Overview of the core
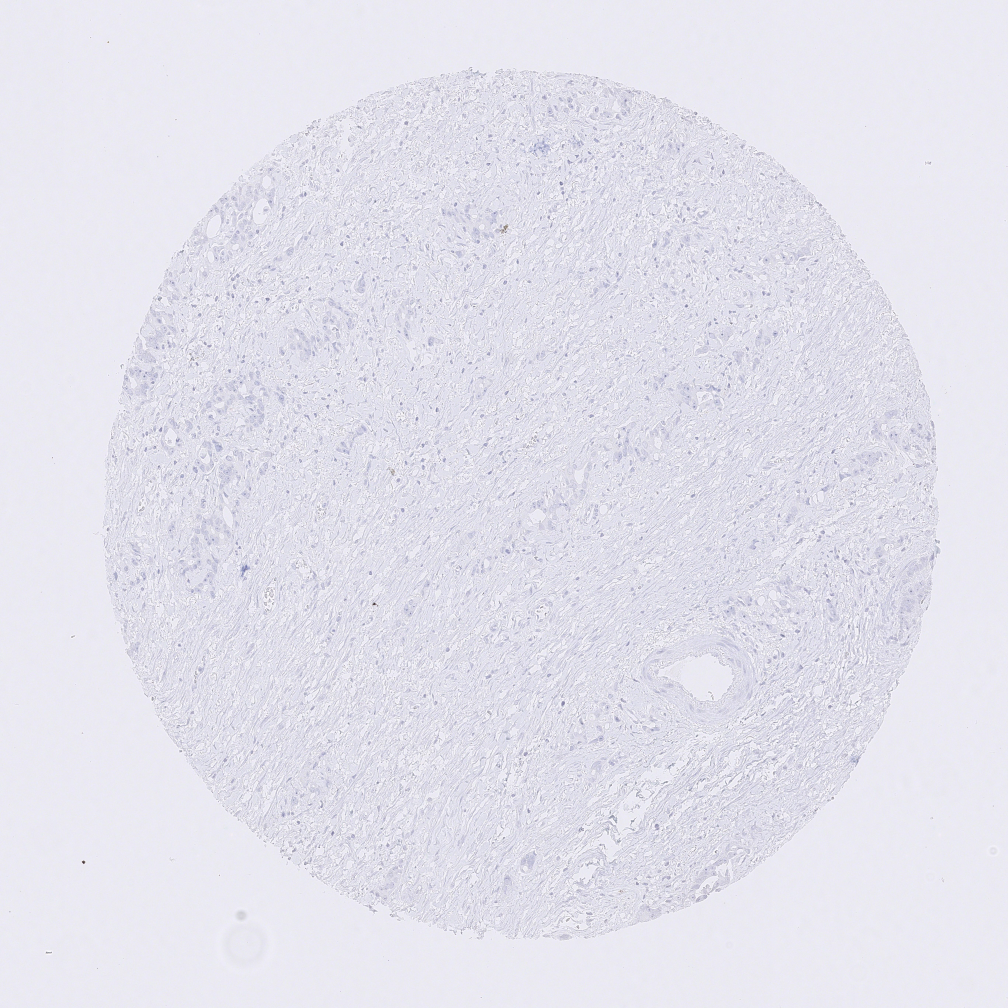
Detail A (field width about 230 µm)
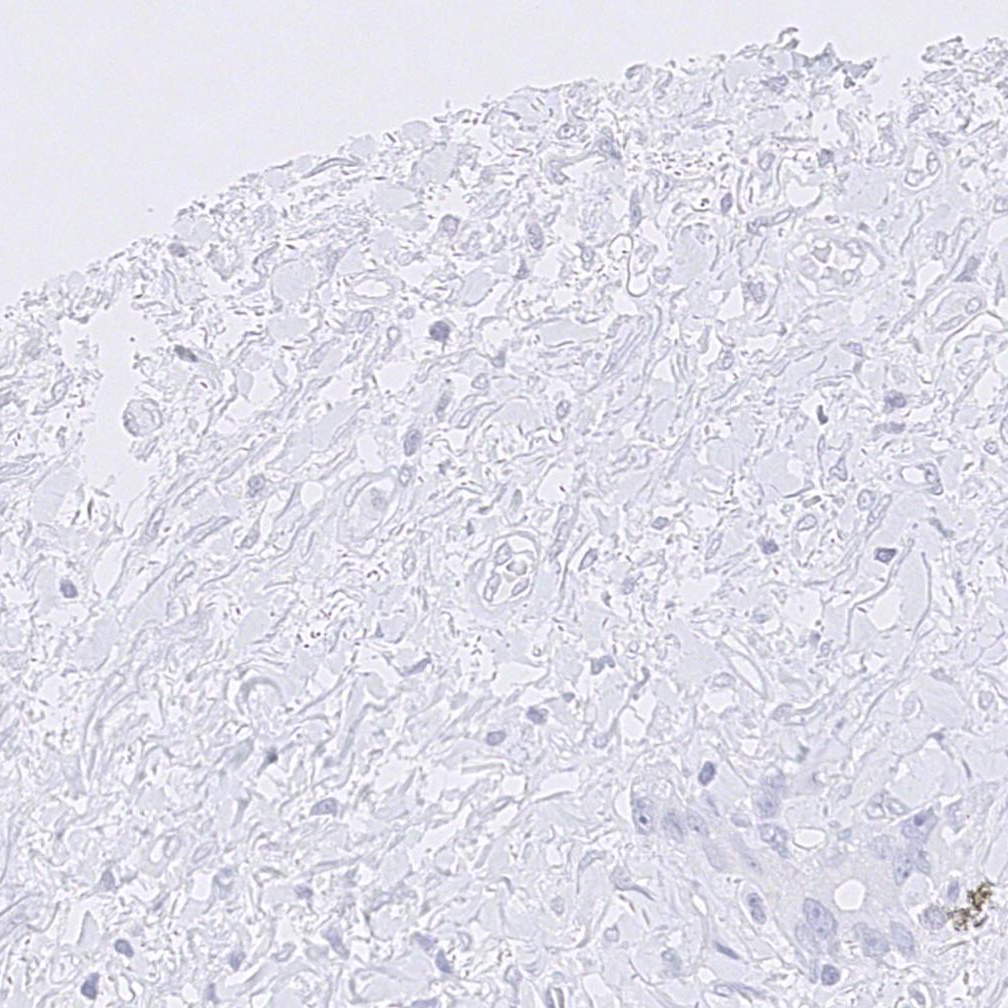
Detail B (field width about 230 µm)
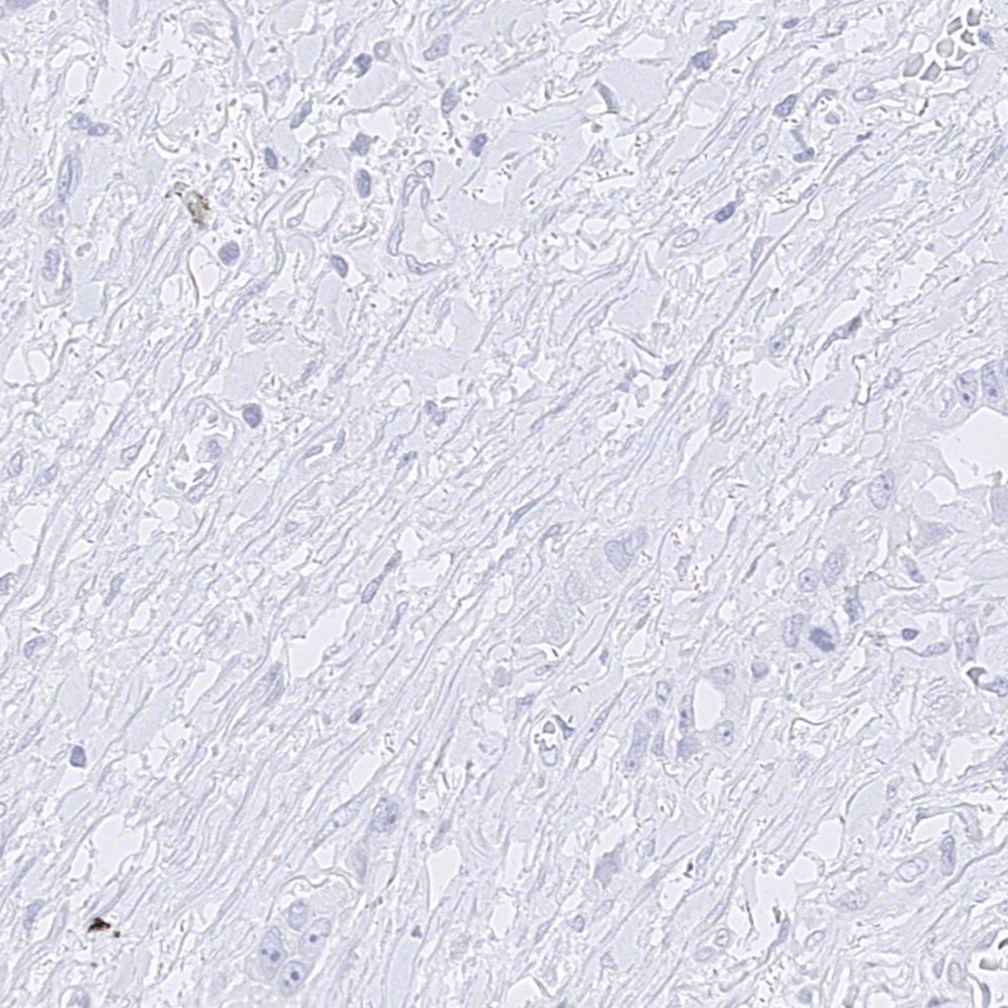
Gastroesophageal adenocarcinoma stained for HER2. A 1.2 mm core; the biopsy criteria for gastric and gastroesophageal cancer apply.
Negative for HER2 by immunohistochemistry (score 0).